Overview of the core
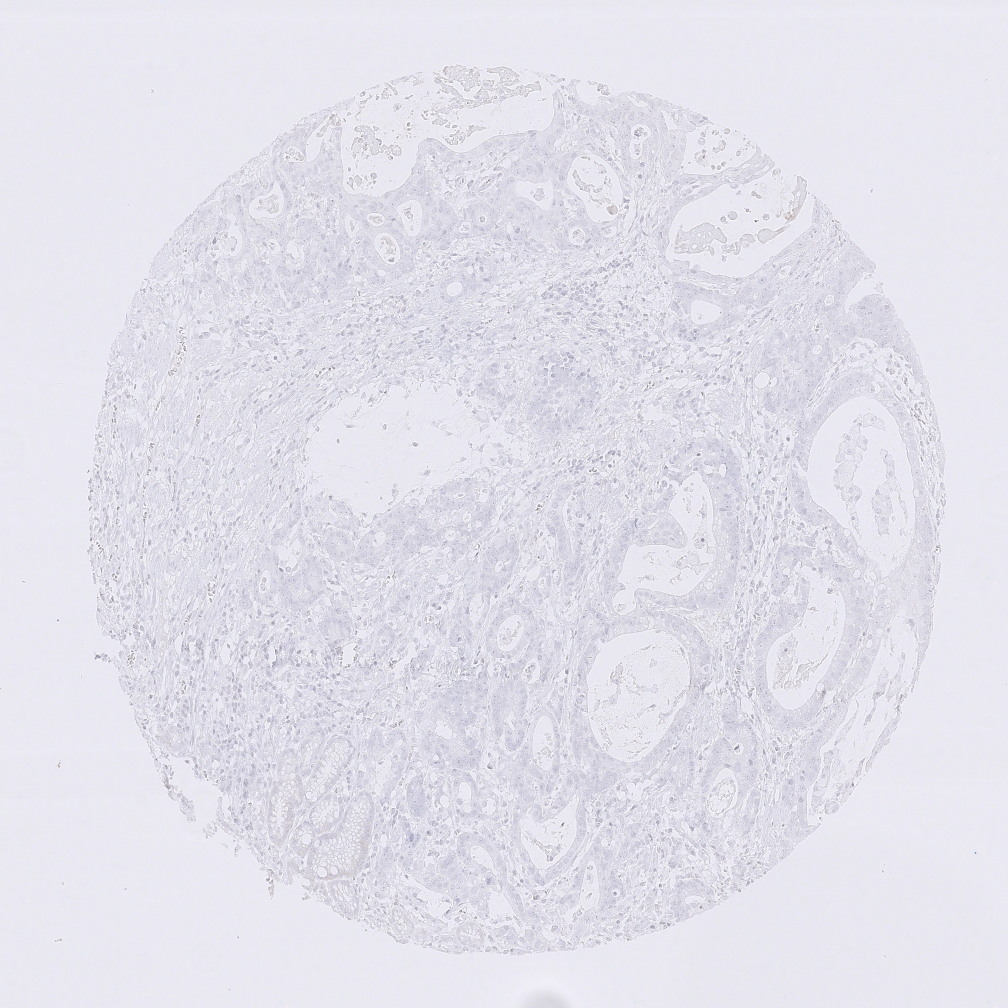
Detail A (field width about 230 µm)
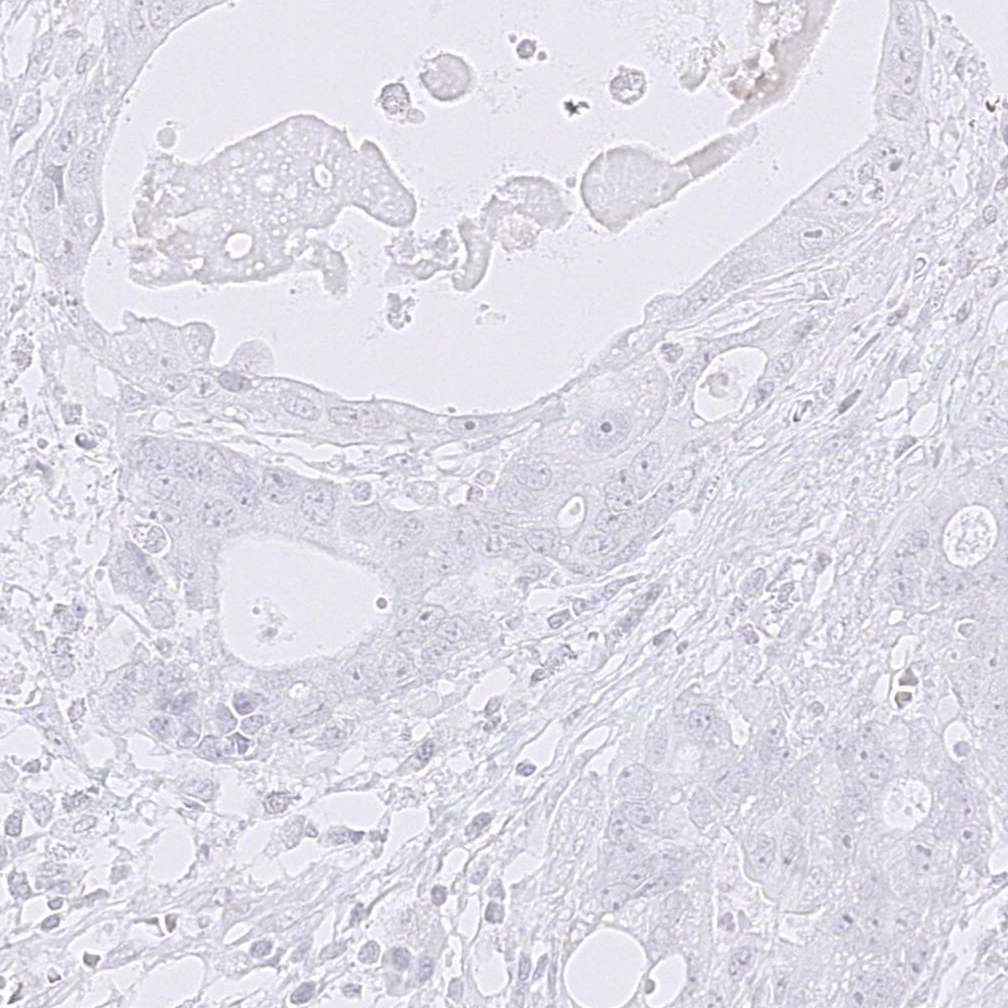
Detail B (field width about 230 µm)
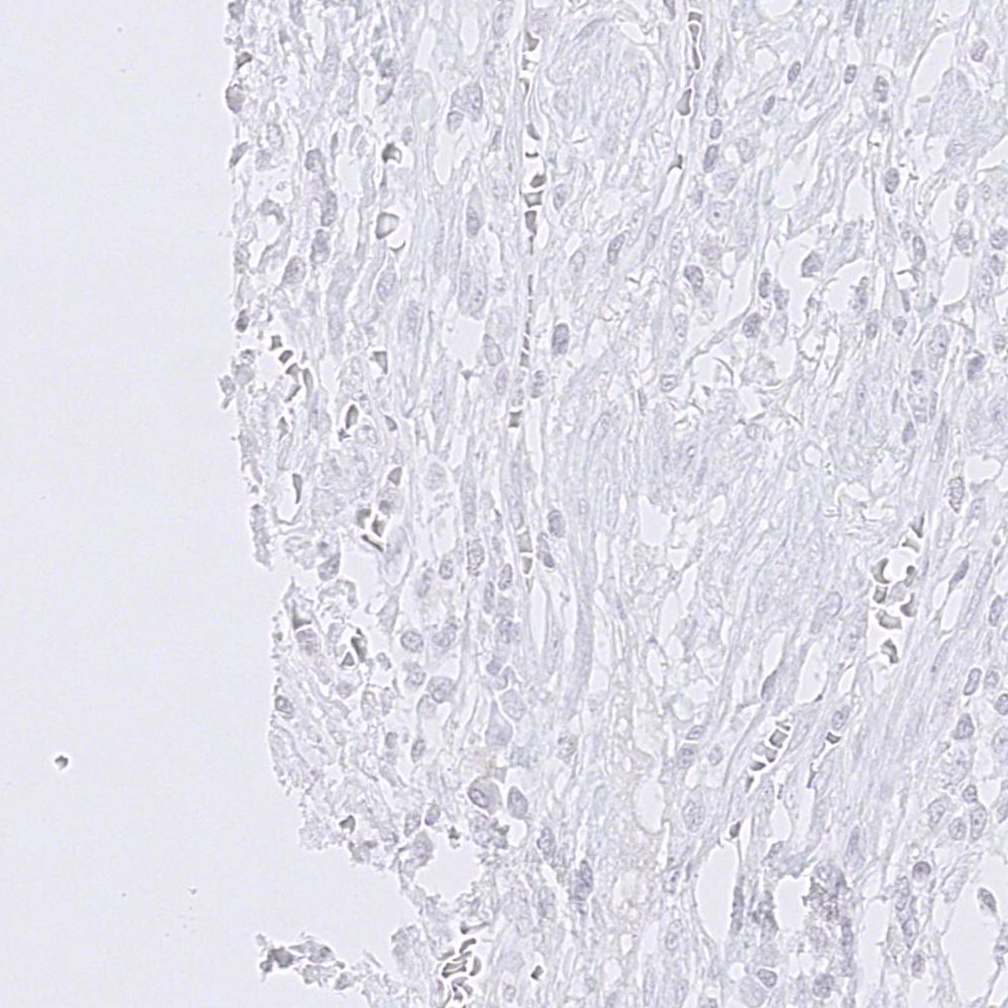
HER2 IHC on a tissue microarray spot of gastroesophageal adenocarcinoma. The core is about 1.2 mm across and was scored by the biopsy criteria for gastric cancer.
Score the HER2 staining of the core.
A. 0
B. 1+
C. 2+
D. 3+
A. 0